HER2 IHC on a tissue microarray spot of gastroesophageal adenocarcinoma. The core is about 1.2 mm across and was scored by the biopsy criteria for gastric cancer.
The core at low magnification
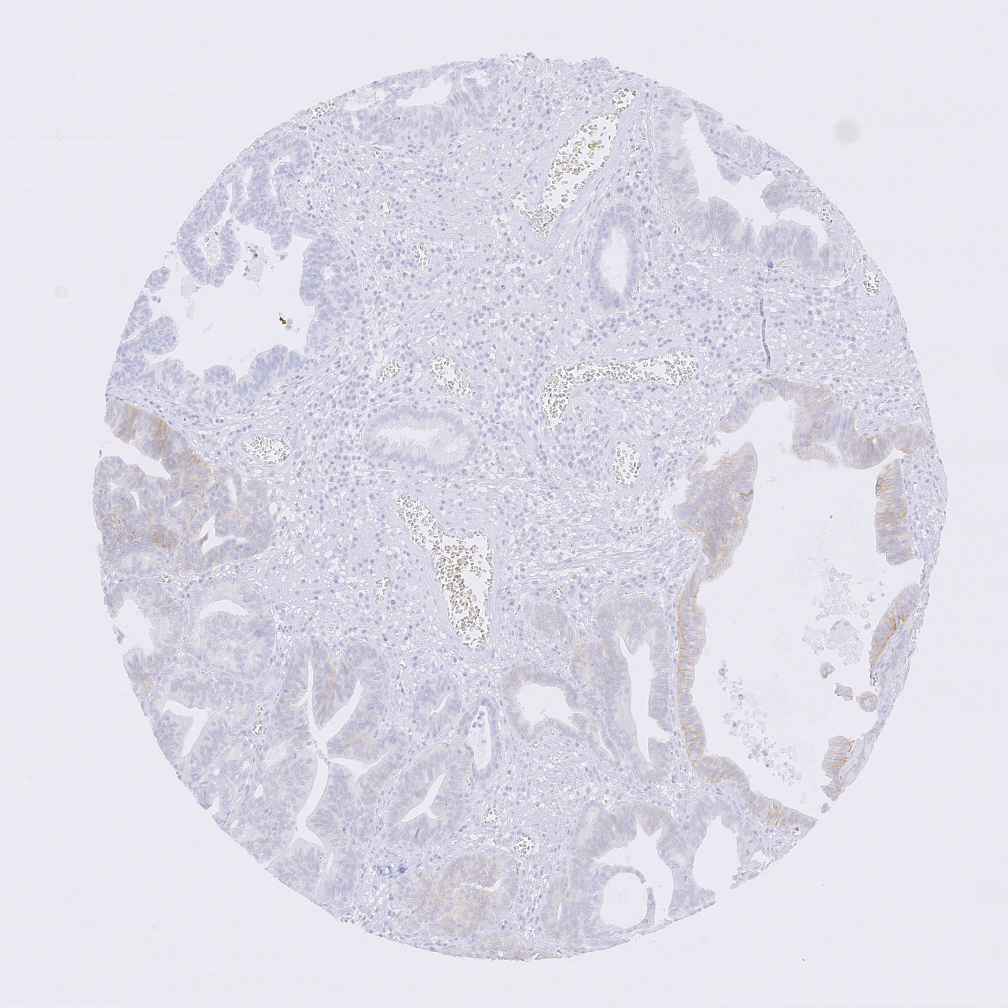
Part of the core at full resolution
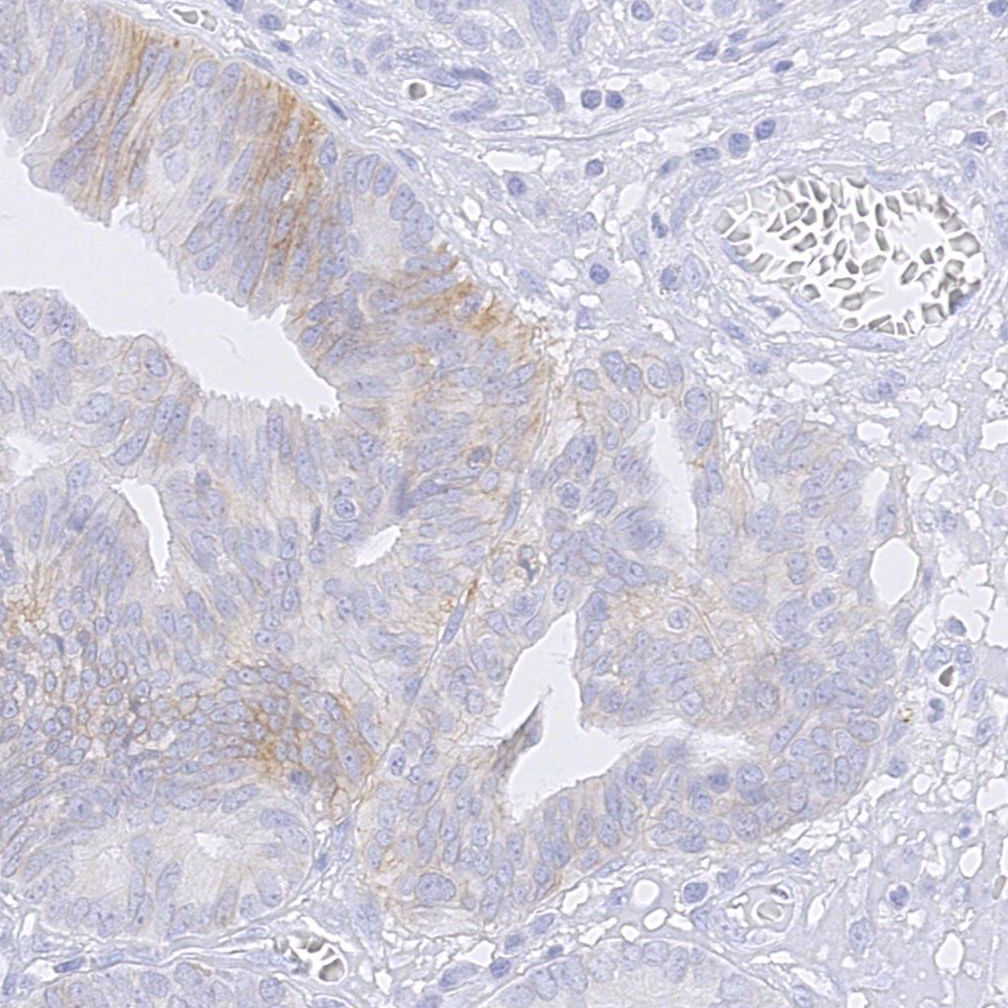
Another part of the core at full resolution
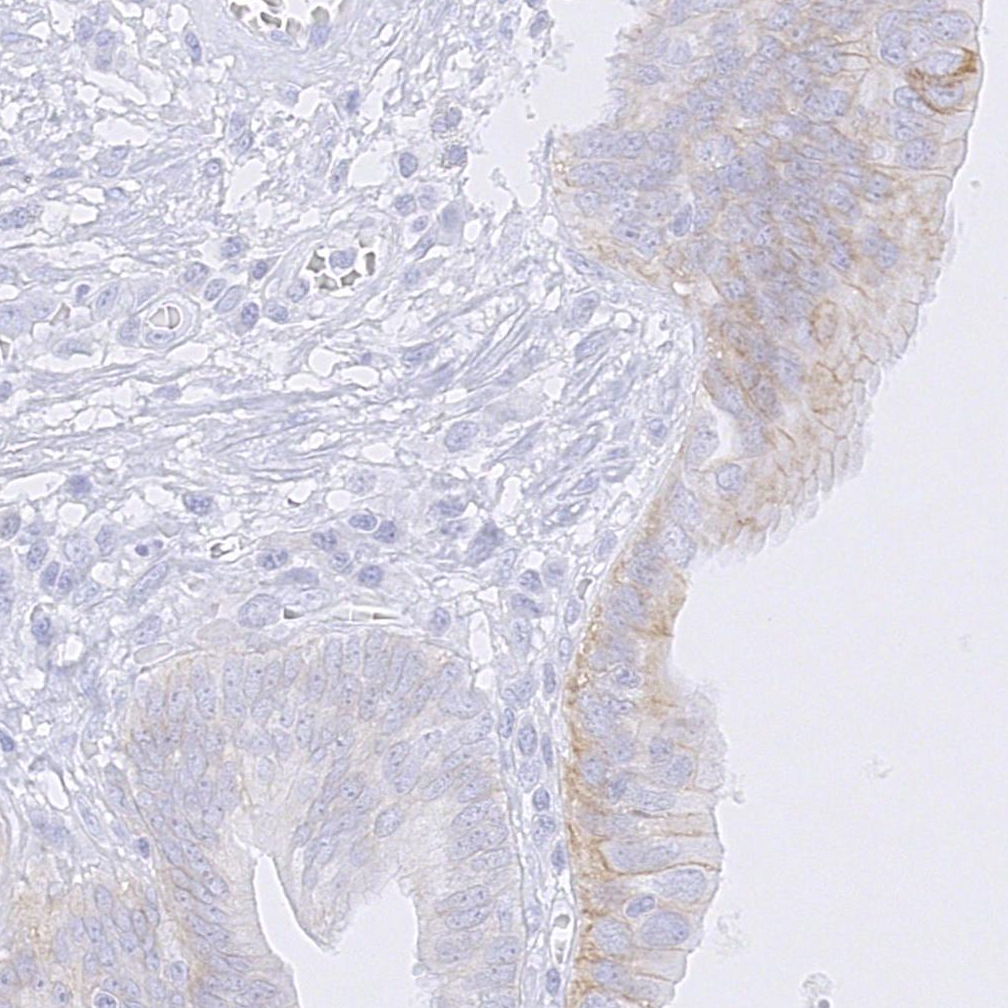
HER2 score: 0
Interpretation: negative